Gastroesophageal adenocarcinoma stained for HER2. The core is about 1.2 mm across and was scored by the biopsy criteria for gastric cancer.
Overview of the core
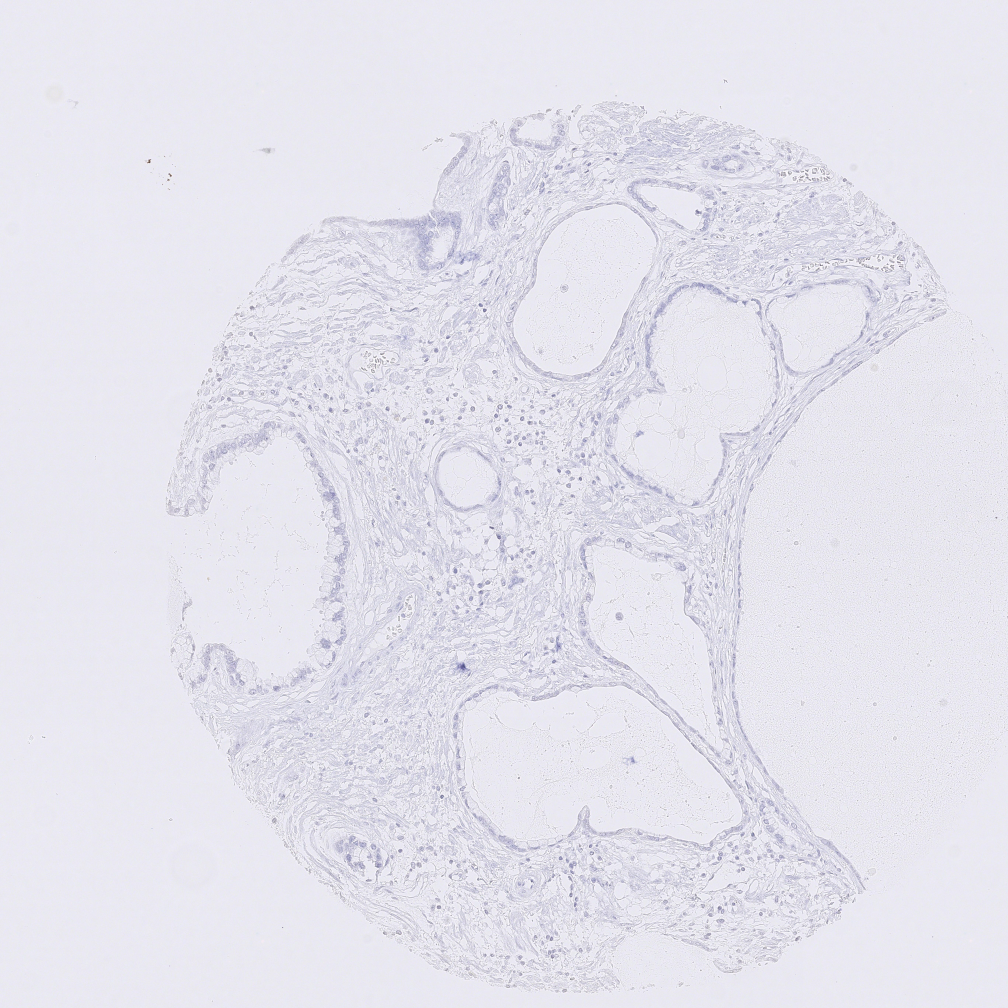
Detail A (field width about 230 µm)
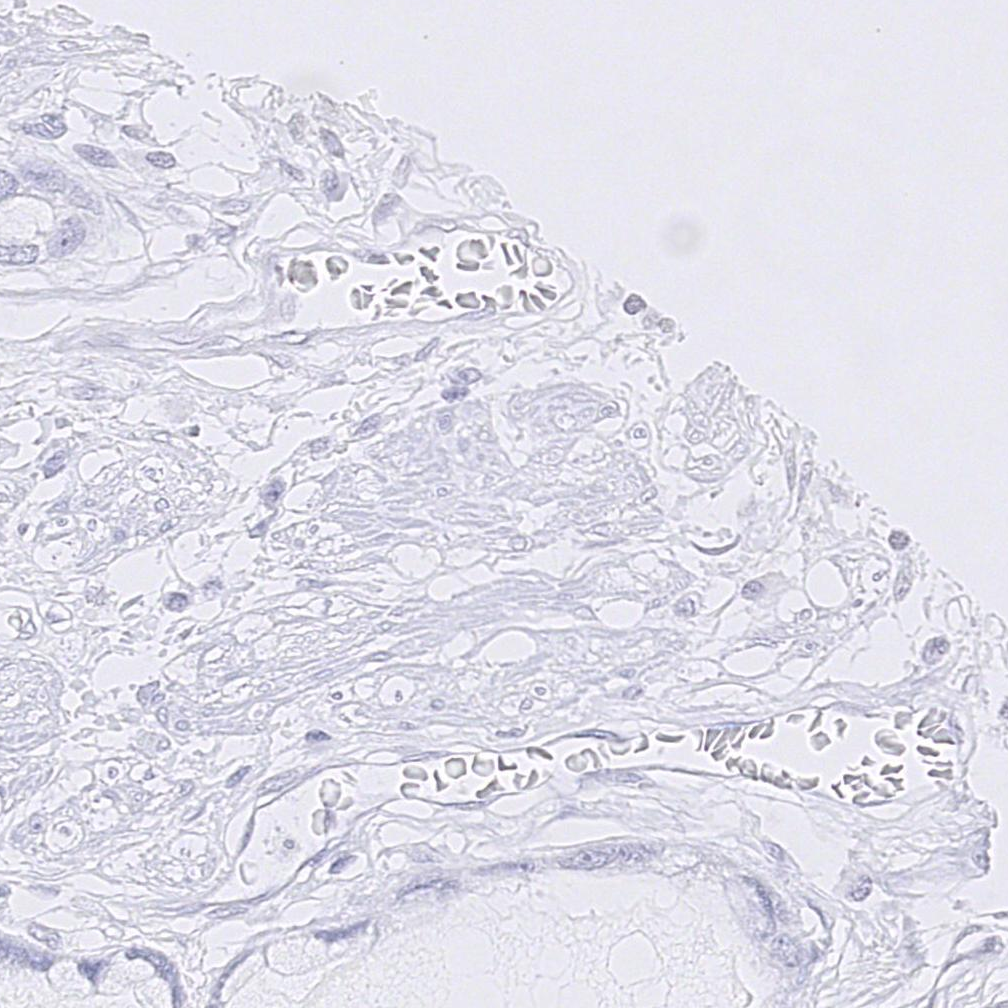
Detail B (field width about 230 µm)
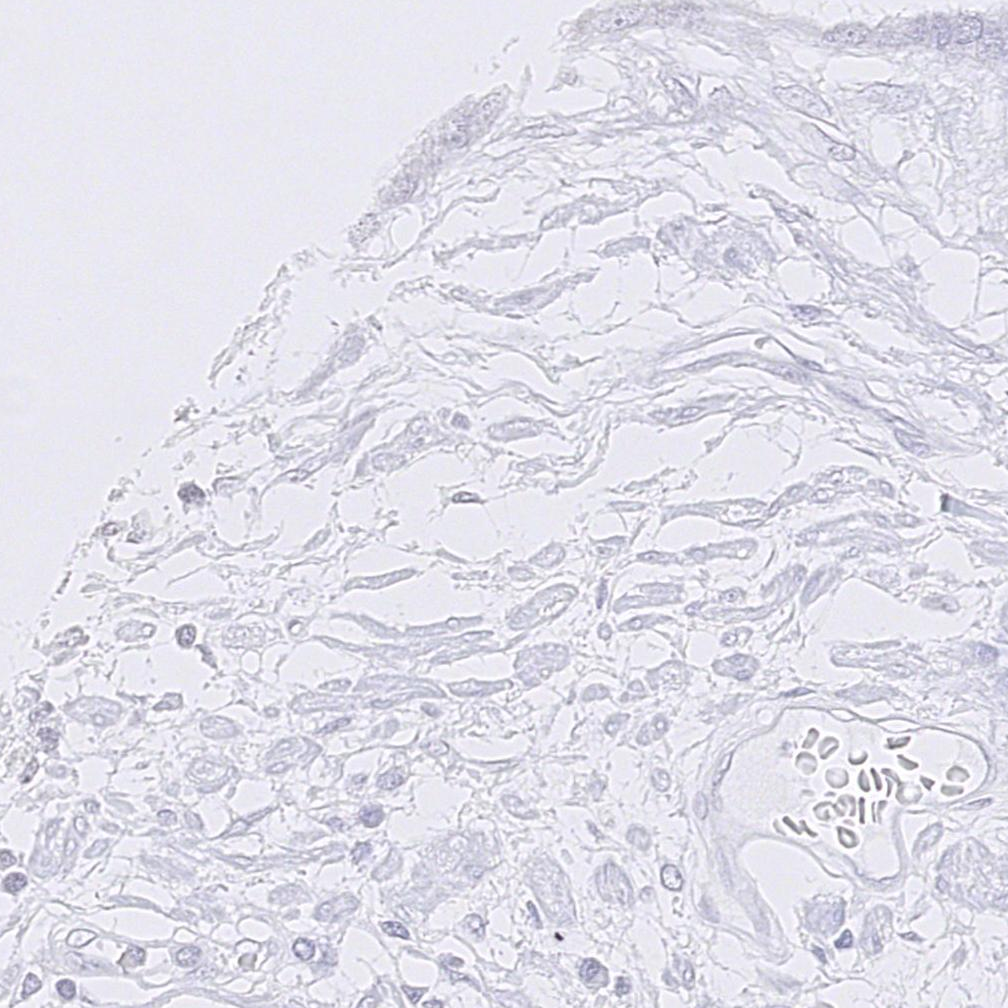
IHC score: 0
Interpretation: negative